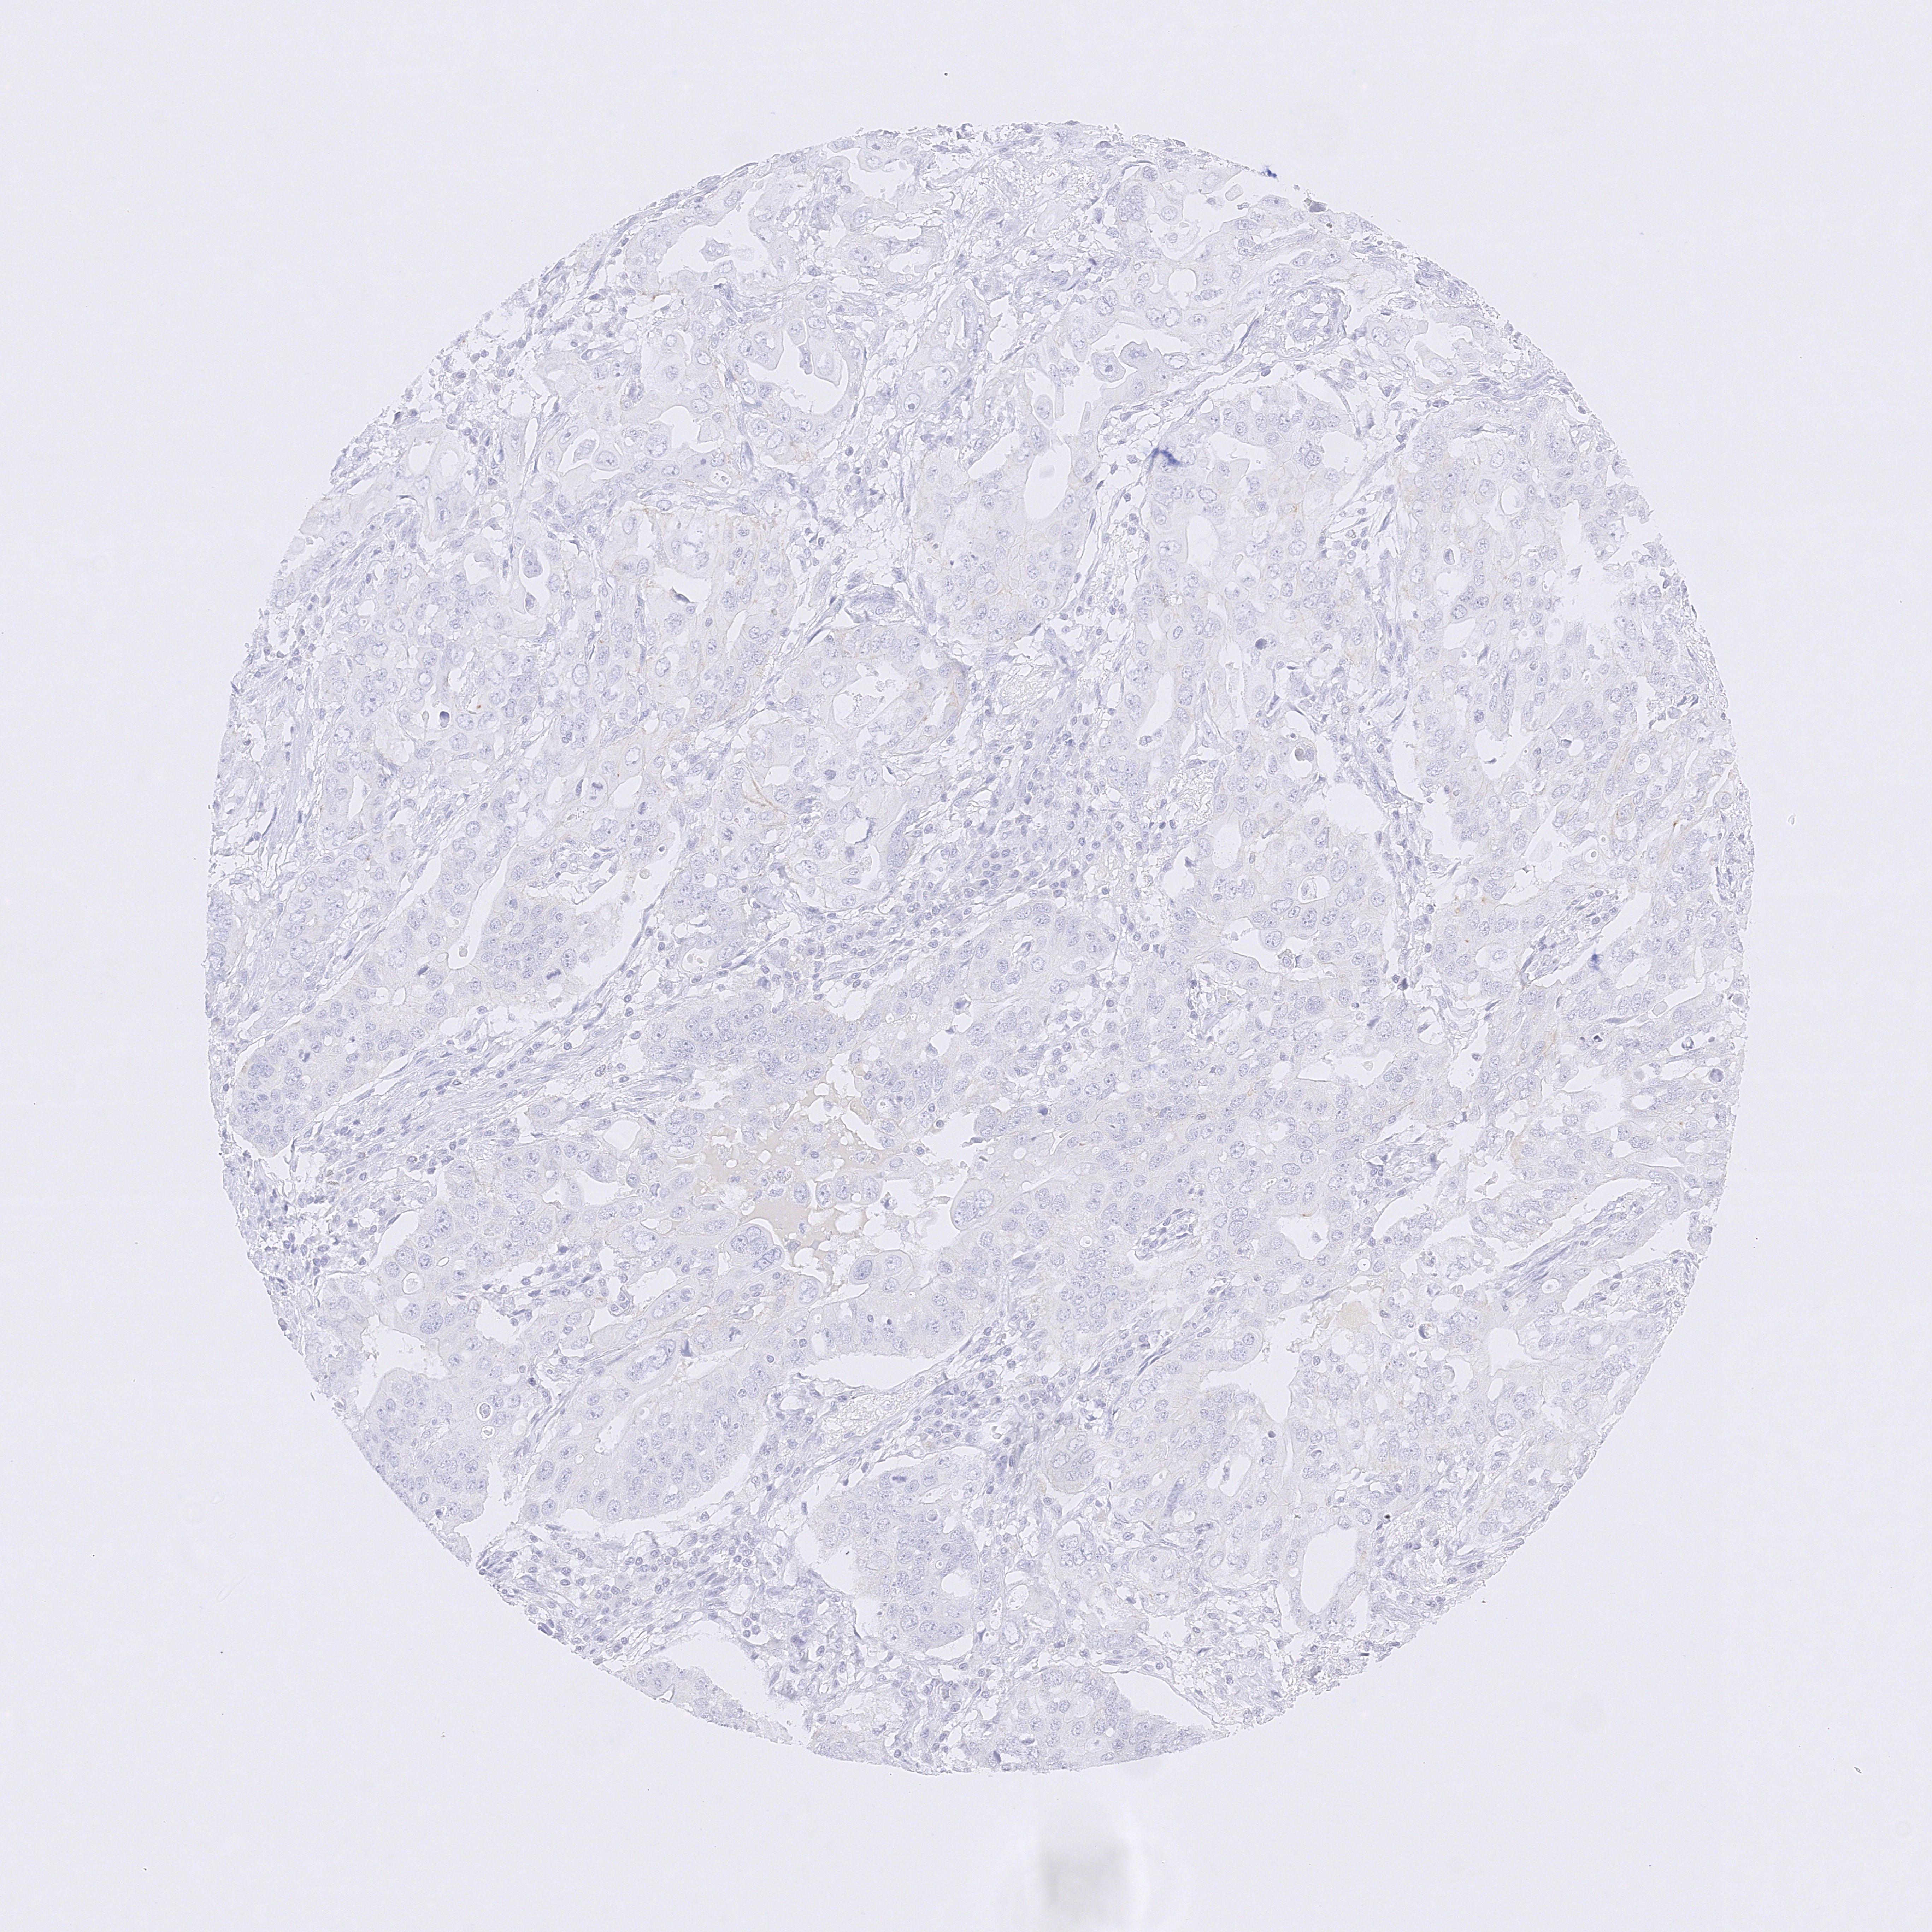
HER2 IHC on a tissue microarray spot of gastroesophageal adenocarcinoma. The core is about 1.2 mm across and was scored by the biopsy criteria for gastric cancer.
IHC score: 0
Interpretation: negative